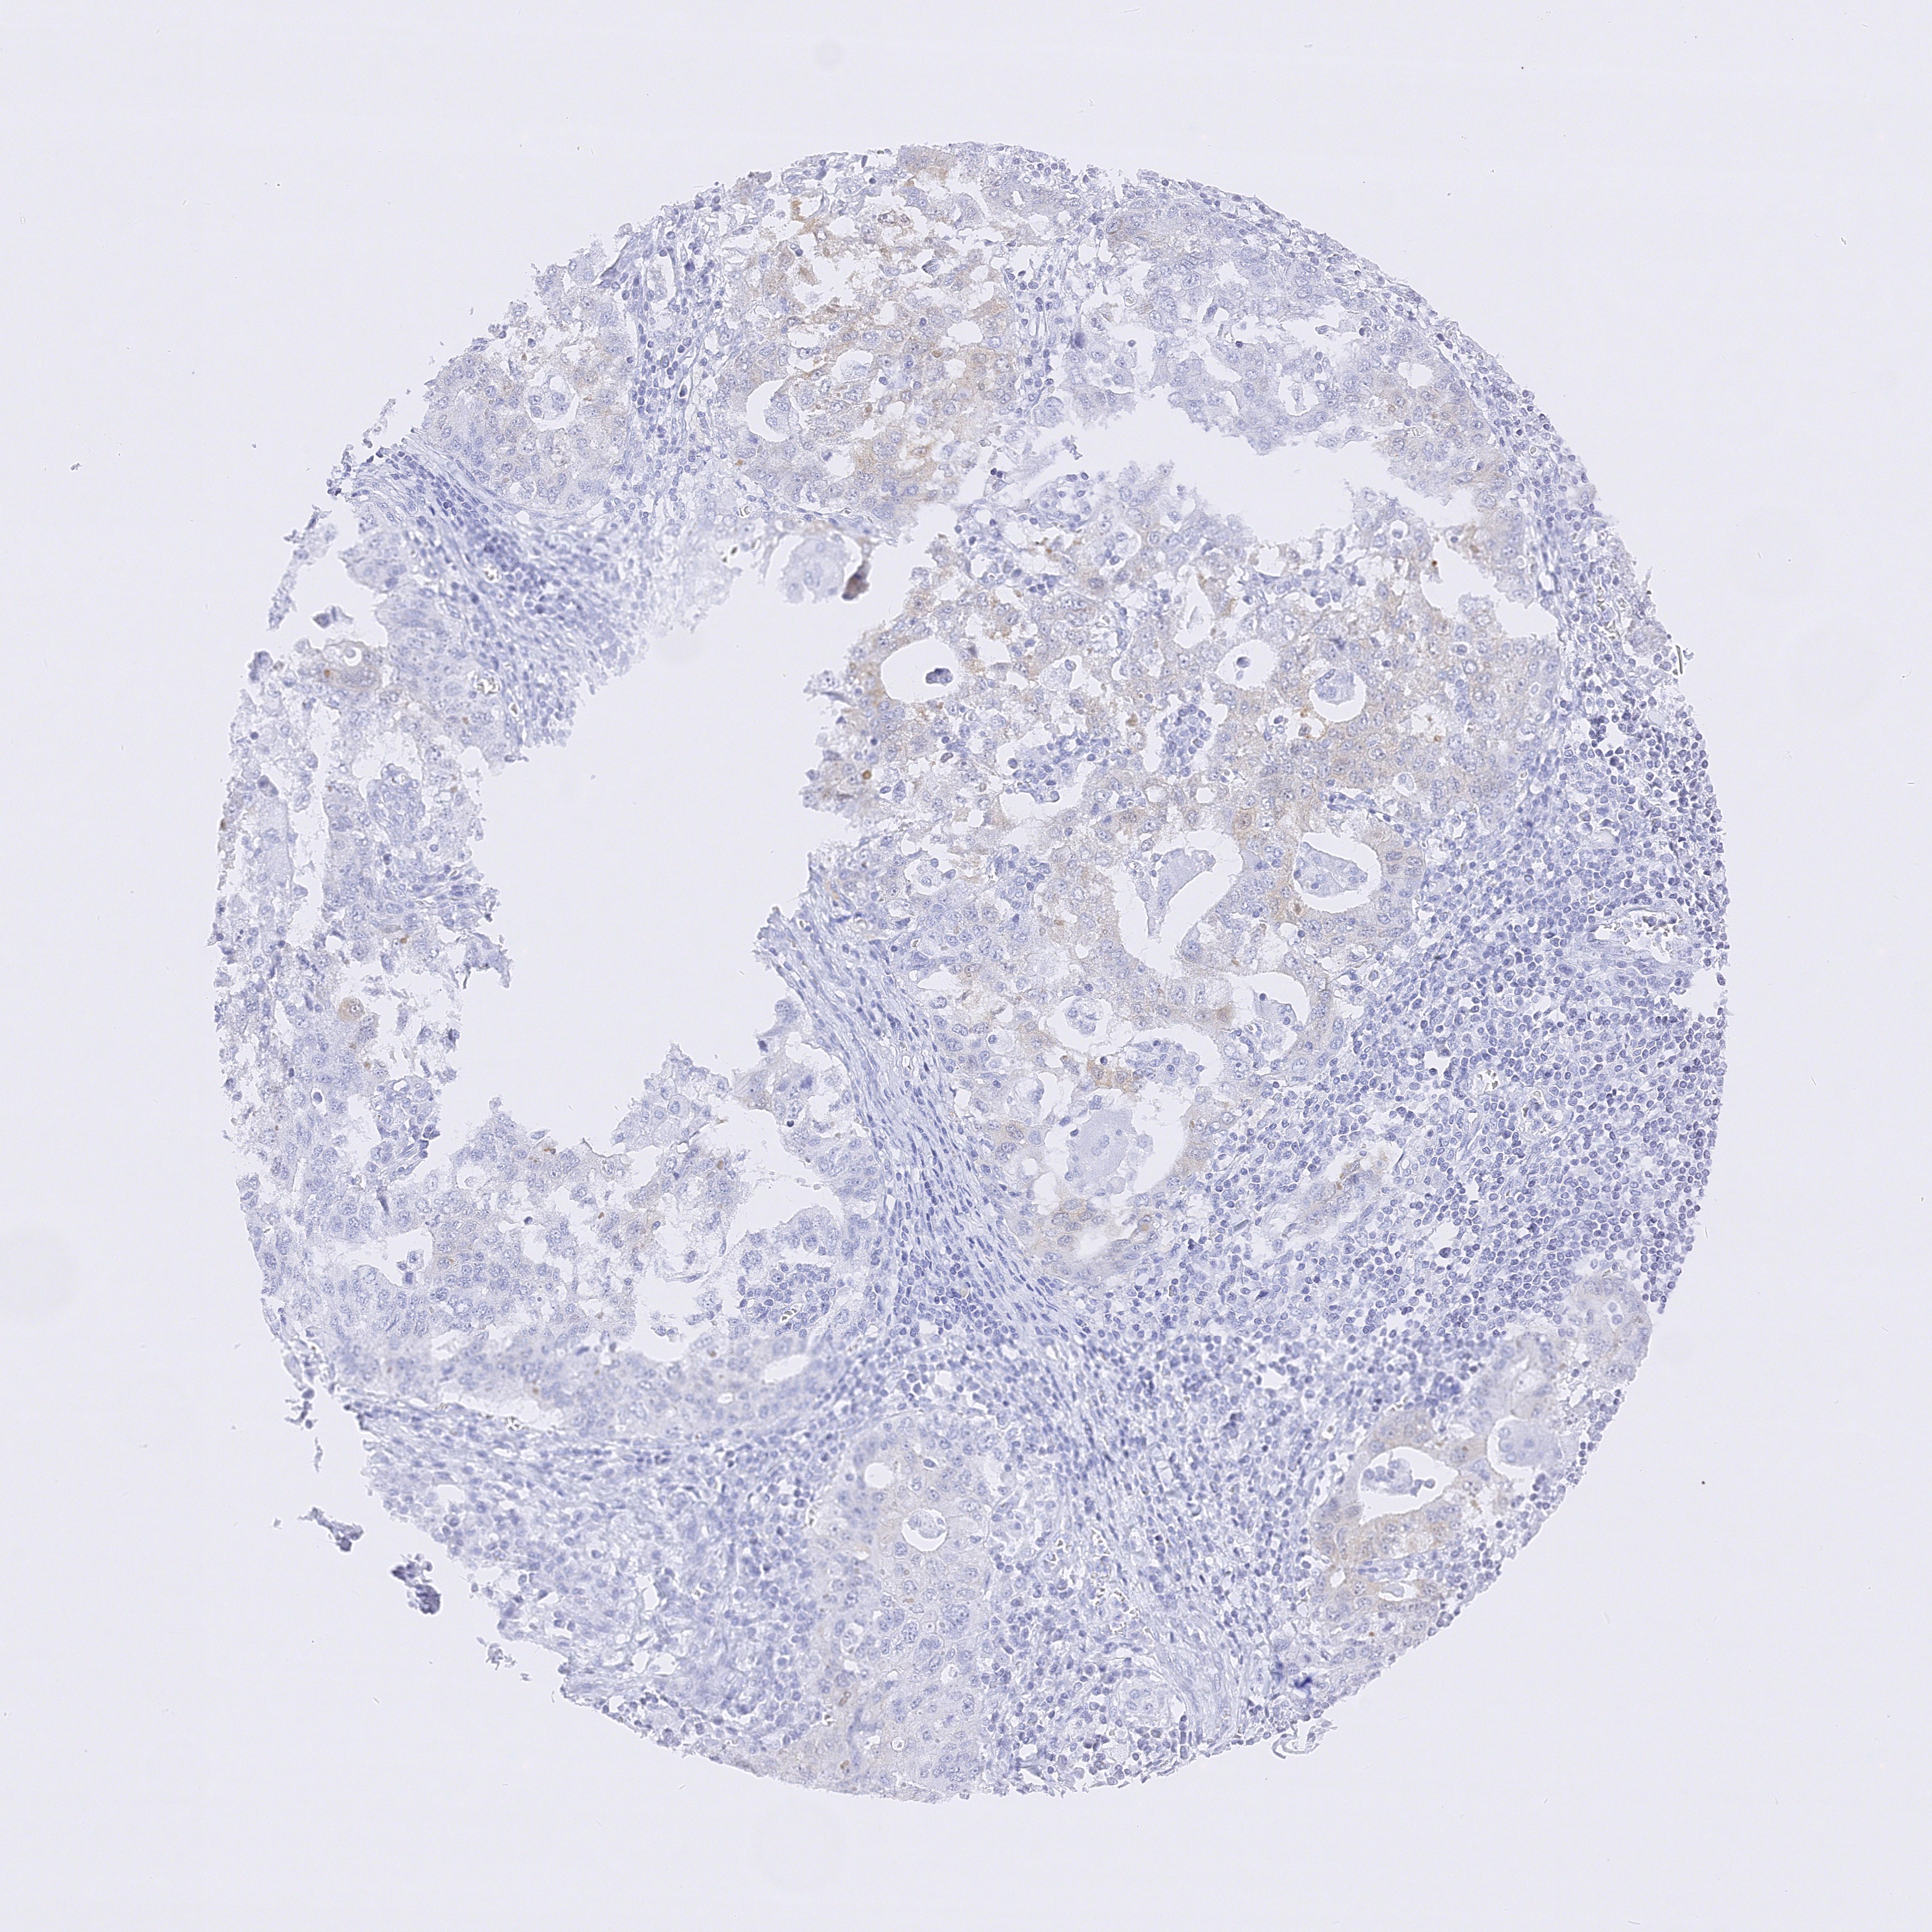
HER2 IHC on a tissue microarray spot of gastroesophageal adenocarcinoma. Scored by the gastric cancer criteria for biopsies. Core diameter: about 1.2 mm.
{"her2_ihc_score": "0", "interpretation": "negative"}